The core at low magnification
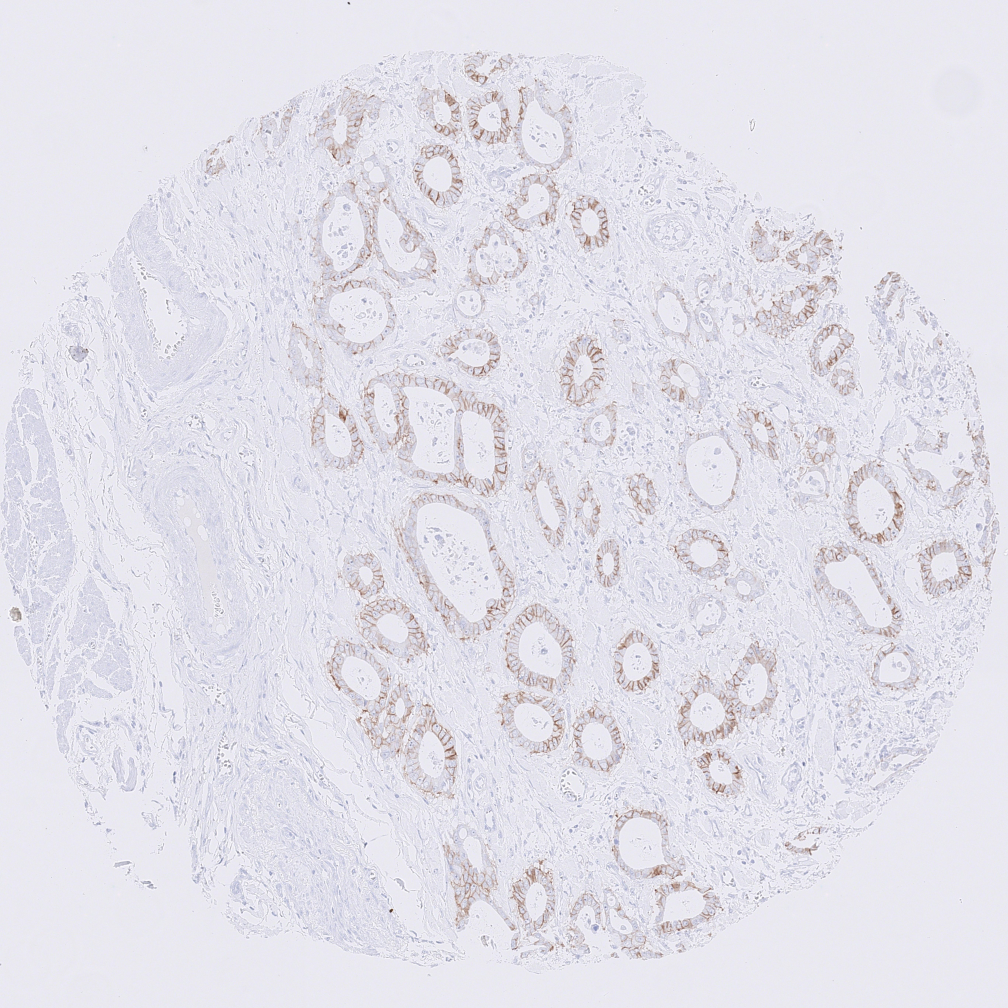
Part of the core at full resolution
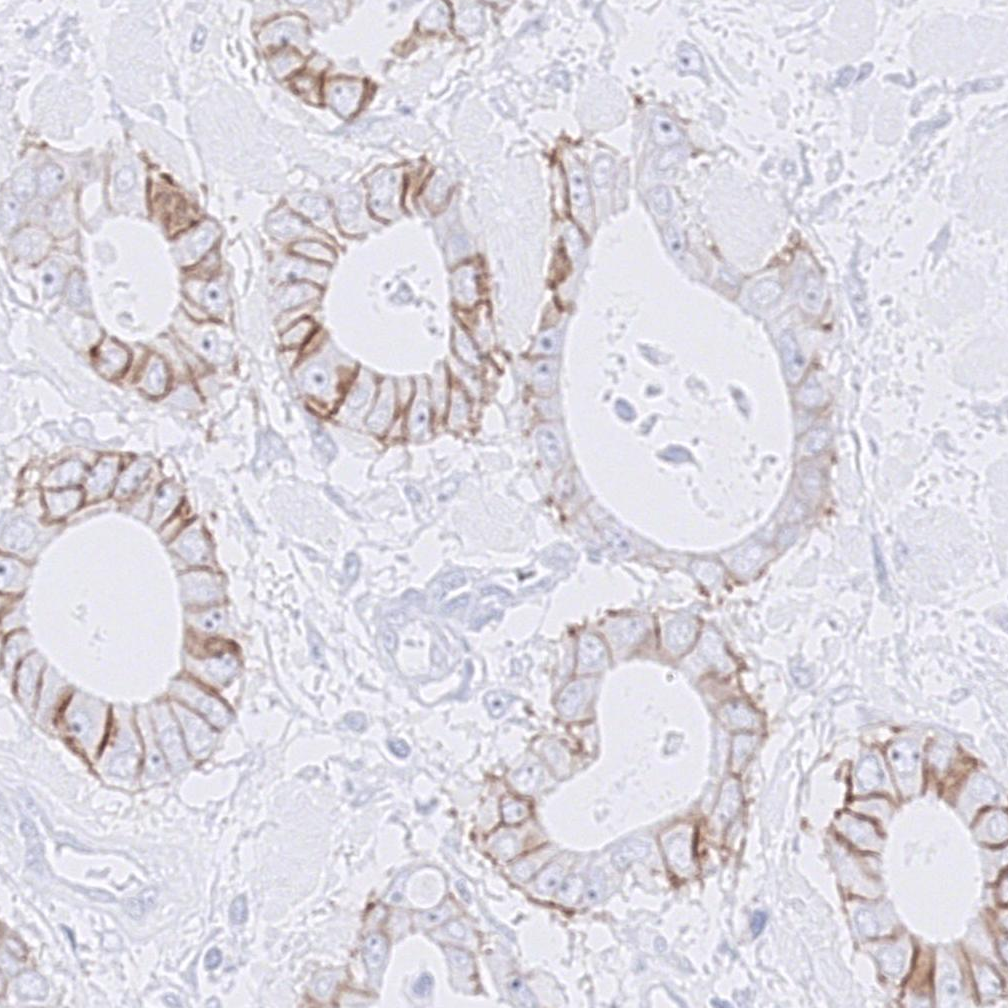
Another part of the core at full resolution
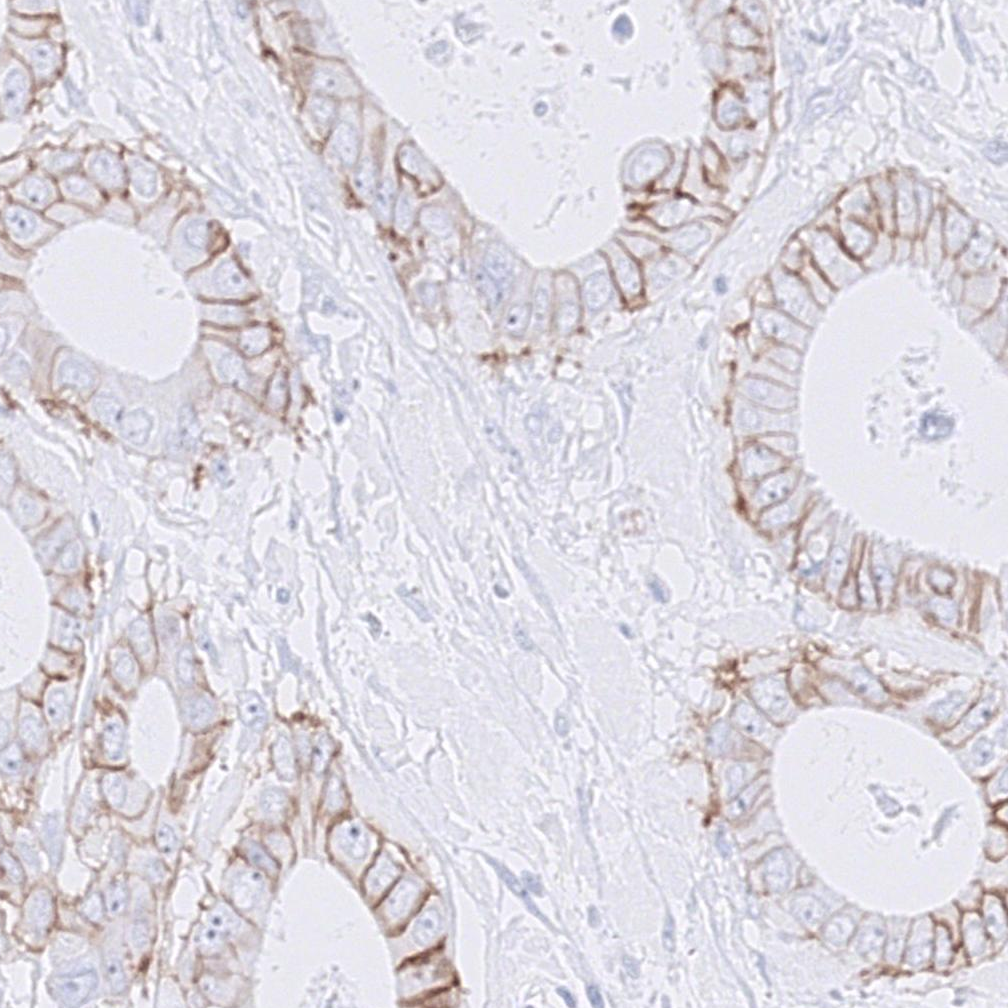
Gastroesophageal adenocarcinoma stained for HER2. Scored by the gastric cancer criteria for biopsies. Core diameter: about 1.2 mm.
IHC score: 3+
Interpretation: positive